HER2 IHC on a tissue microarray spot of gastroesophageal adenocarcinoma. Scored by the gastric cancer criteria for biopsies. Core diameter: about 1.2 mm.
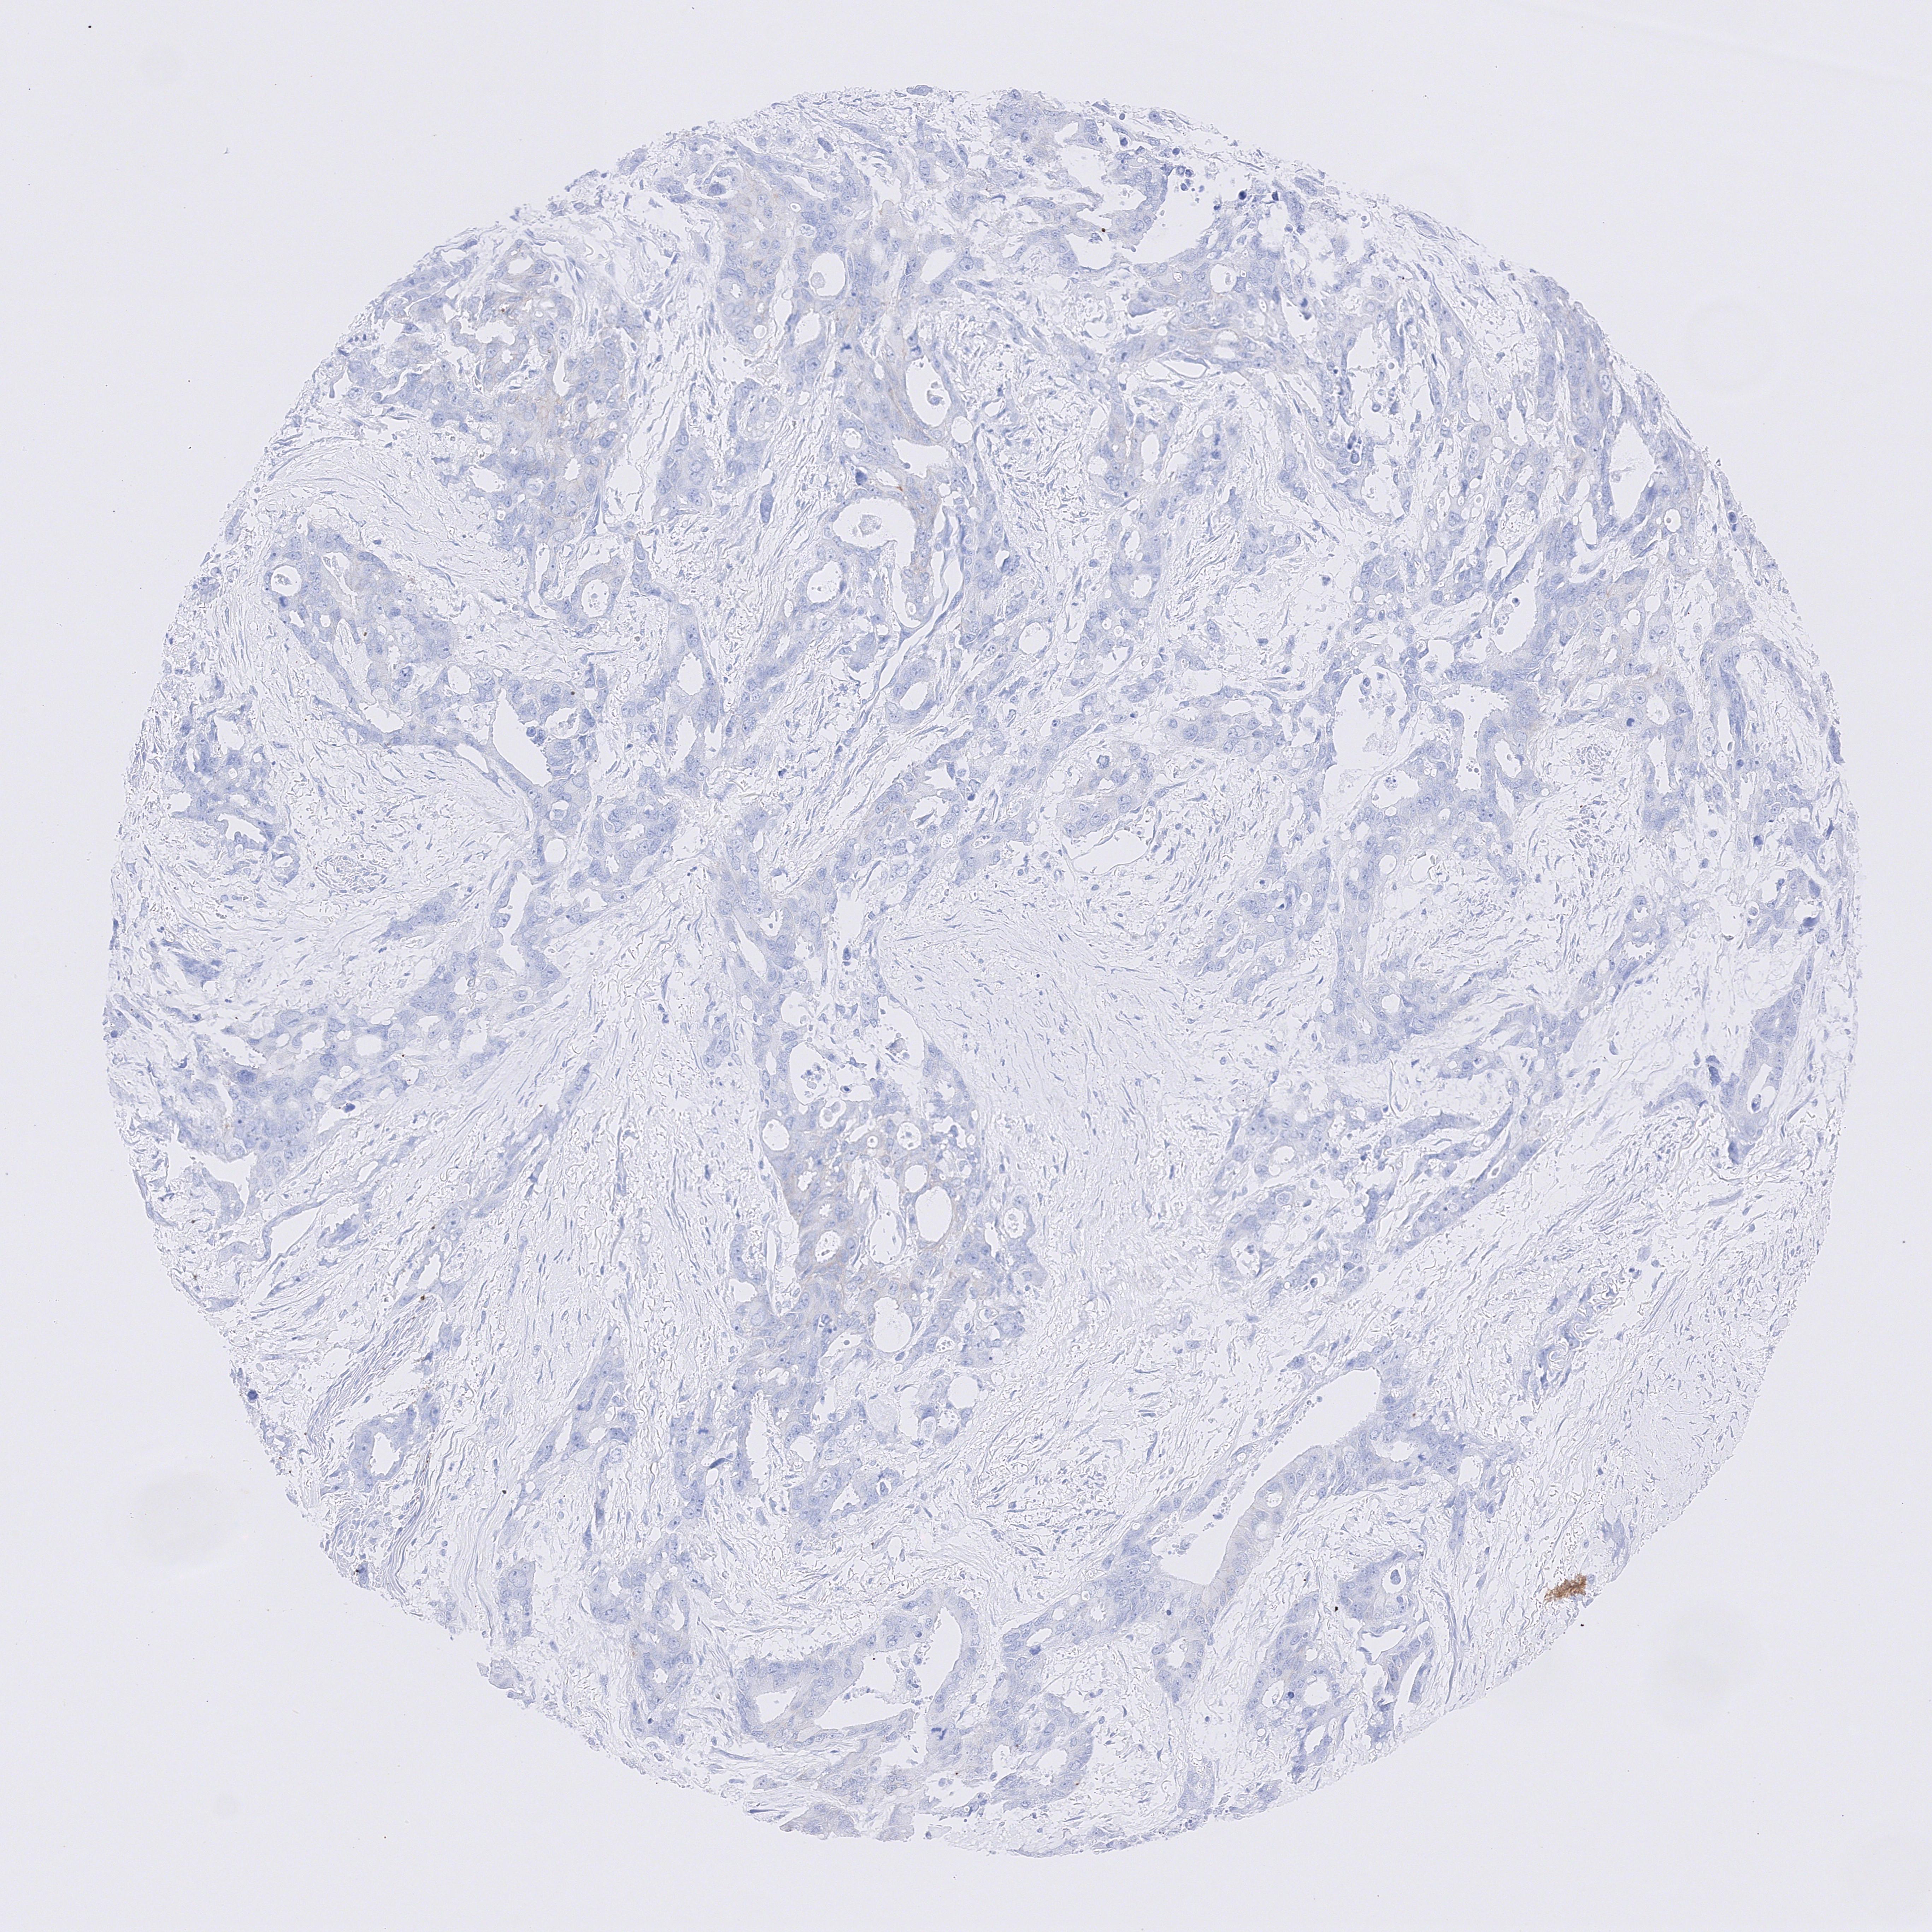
HER2 score 0, defined as no group of 5 or more tumor cells with membrane staining. The result is negative.